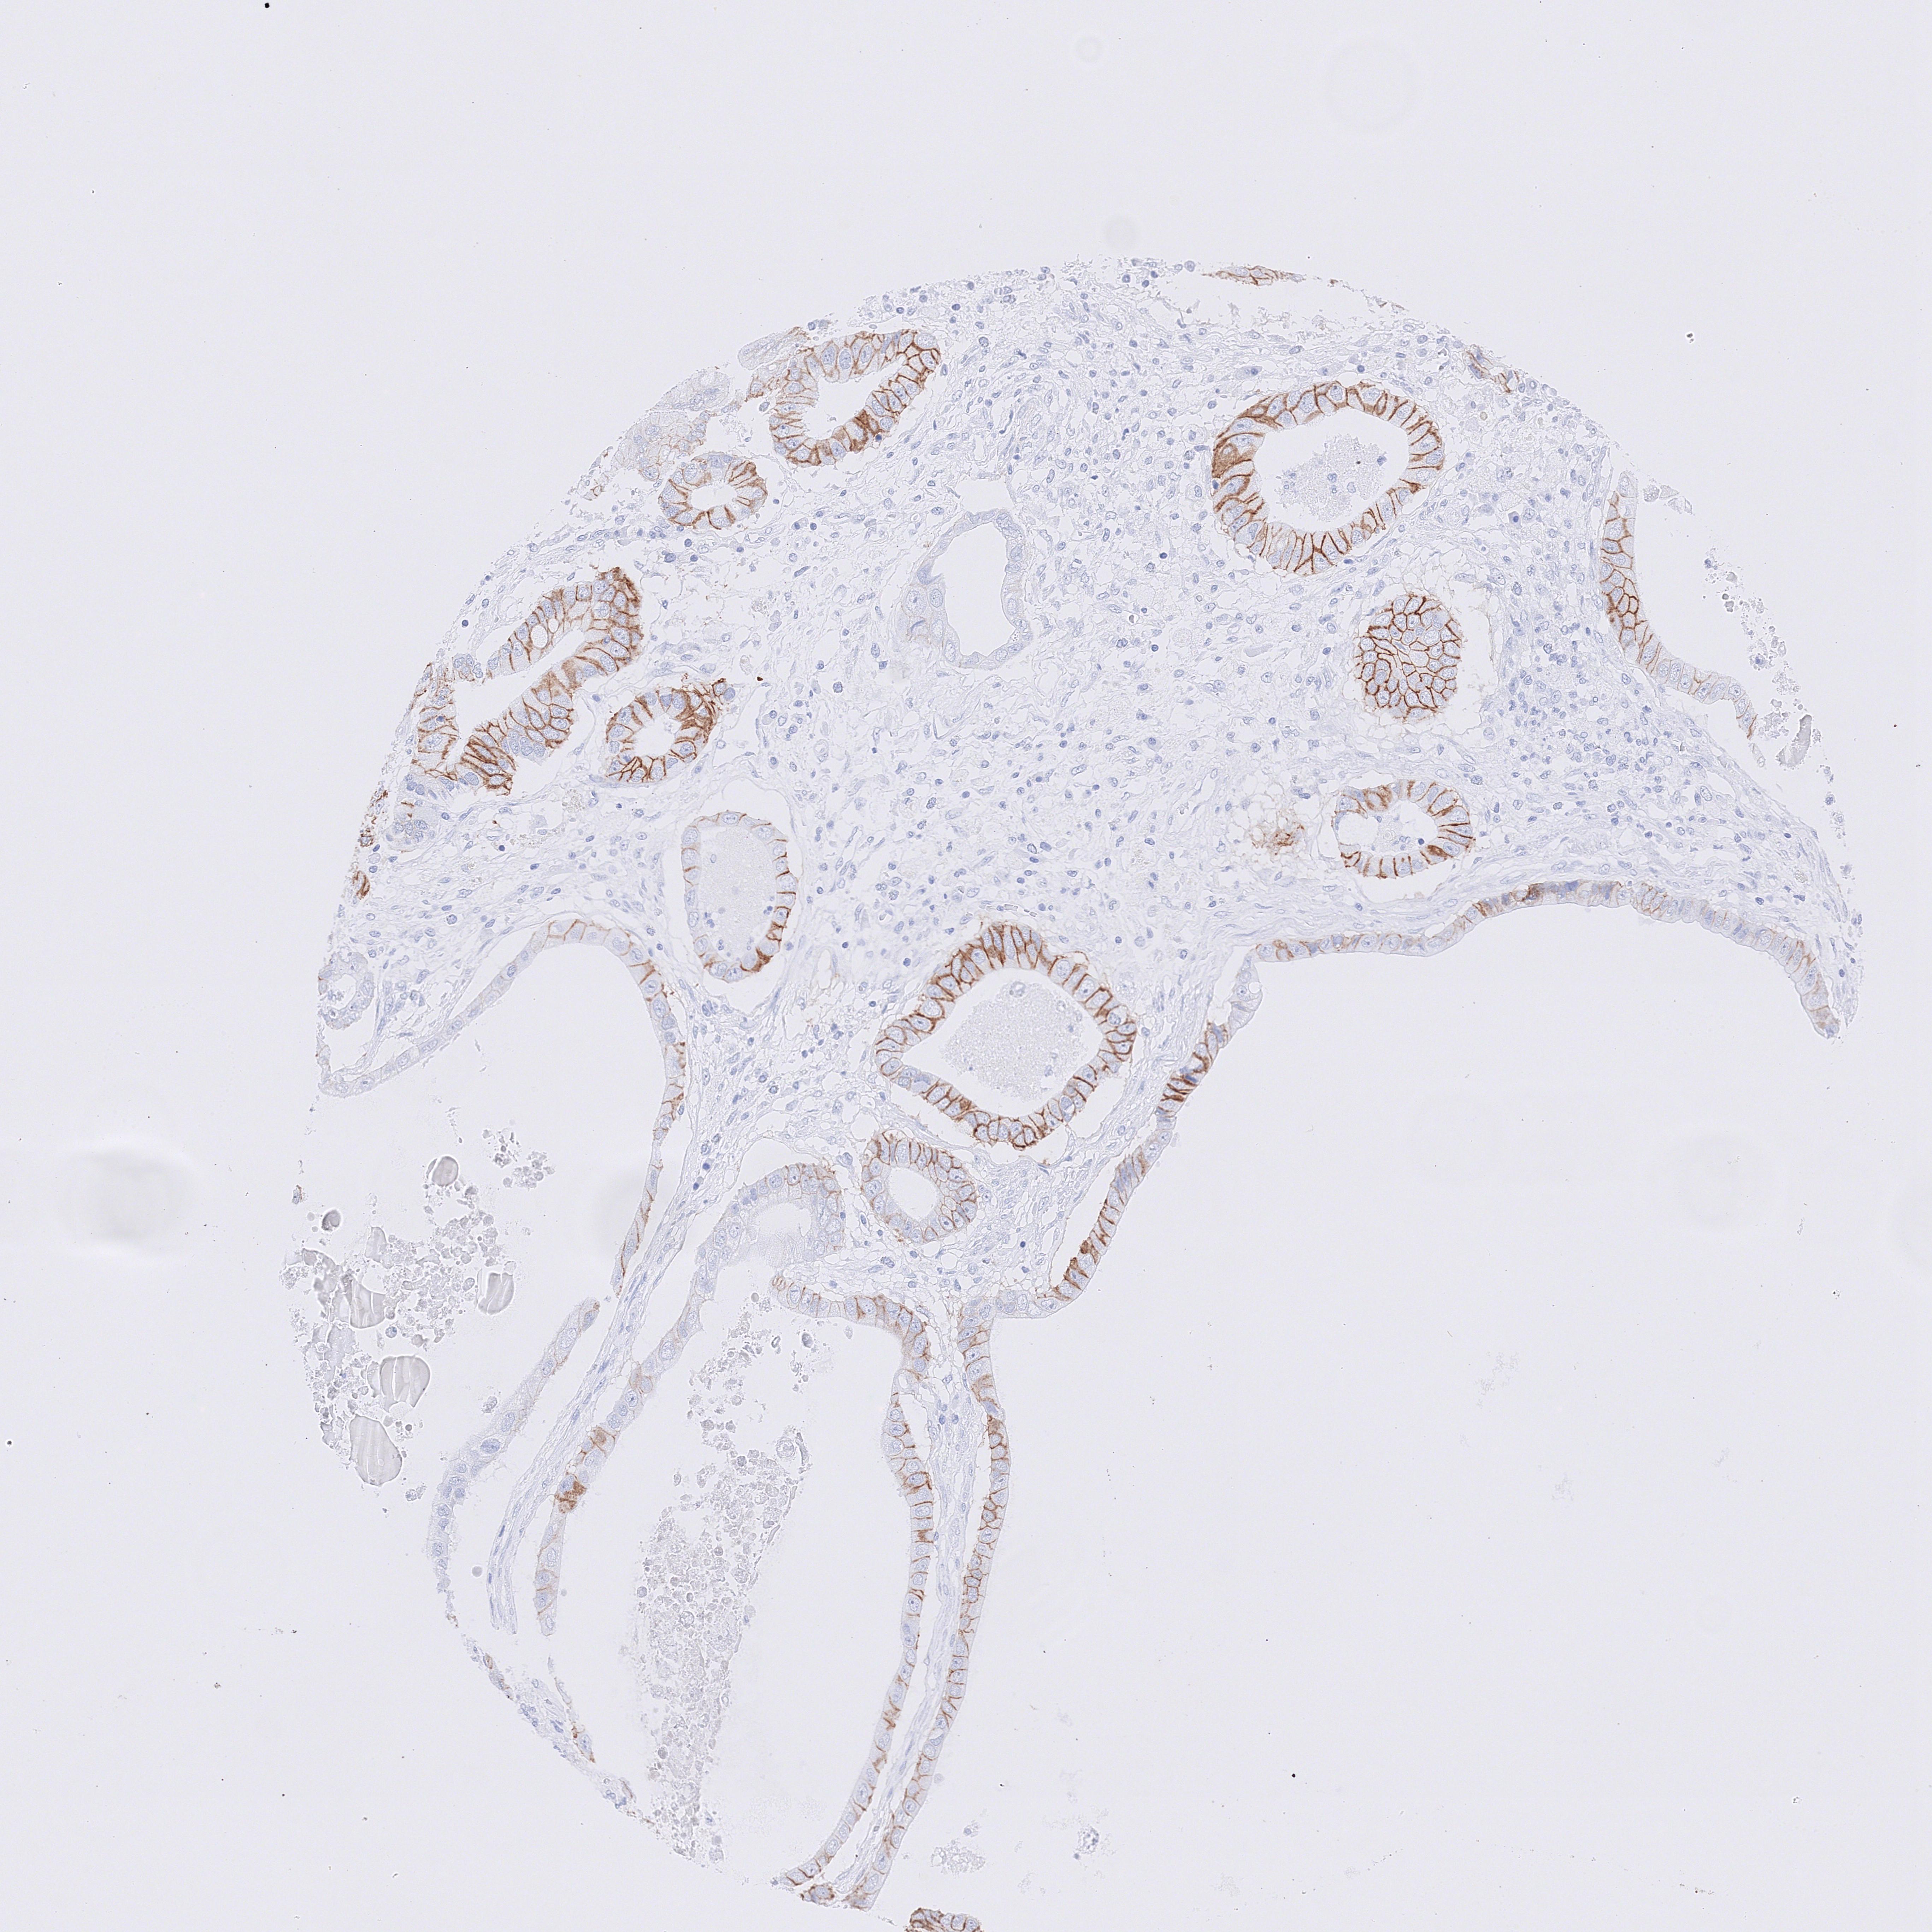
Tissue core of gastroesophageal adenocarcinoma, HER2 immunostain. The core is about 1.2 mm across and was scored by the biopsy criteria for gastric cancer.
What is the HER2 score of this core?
HER2 score: 3+ (positive).